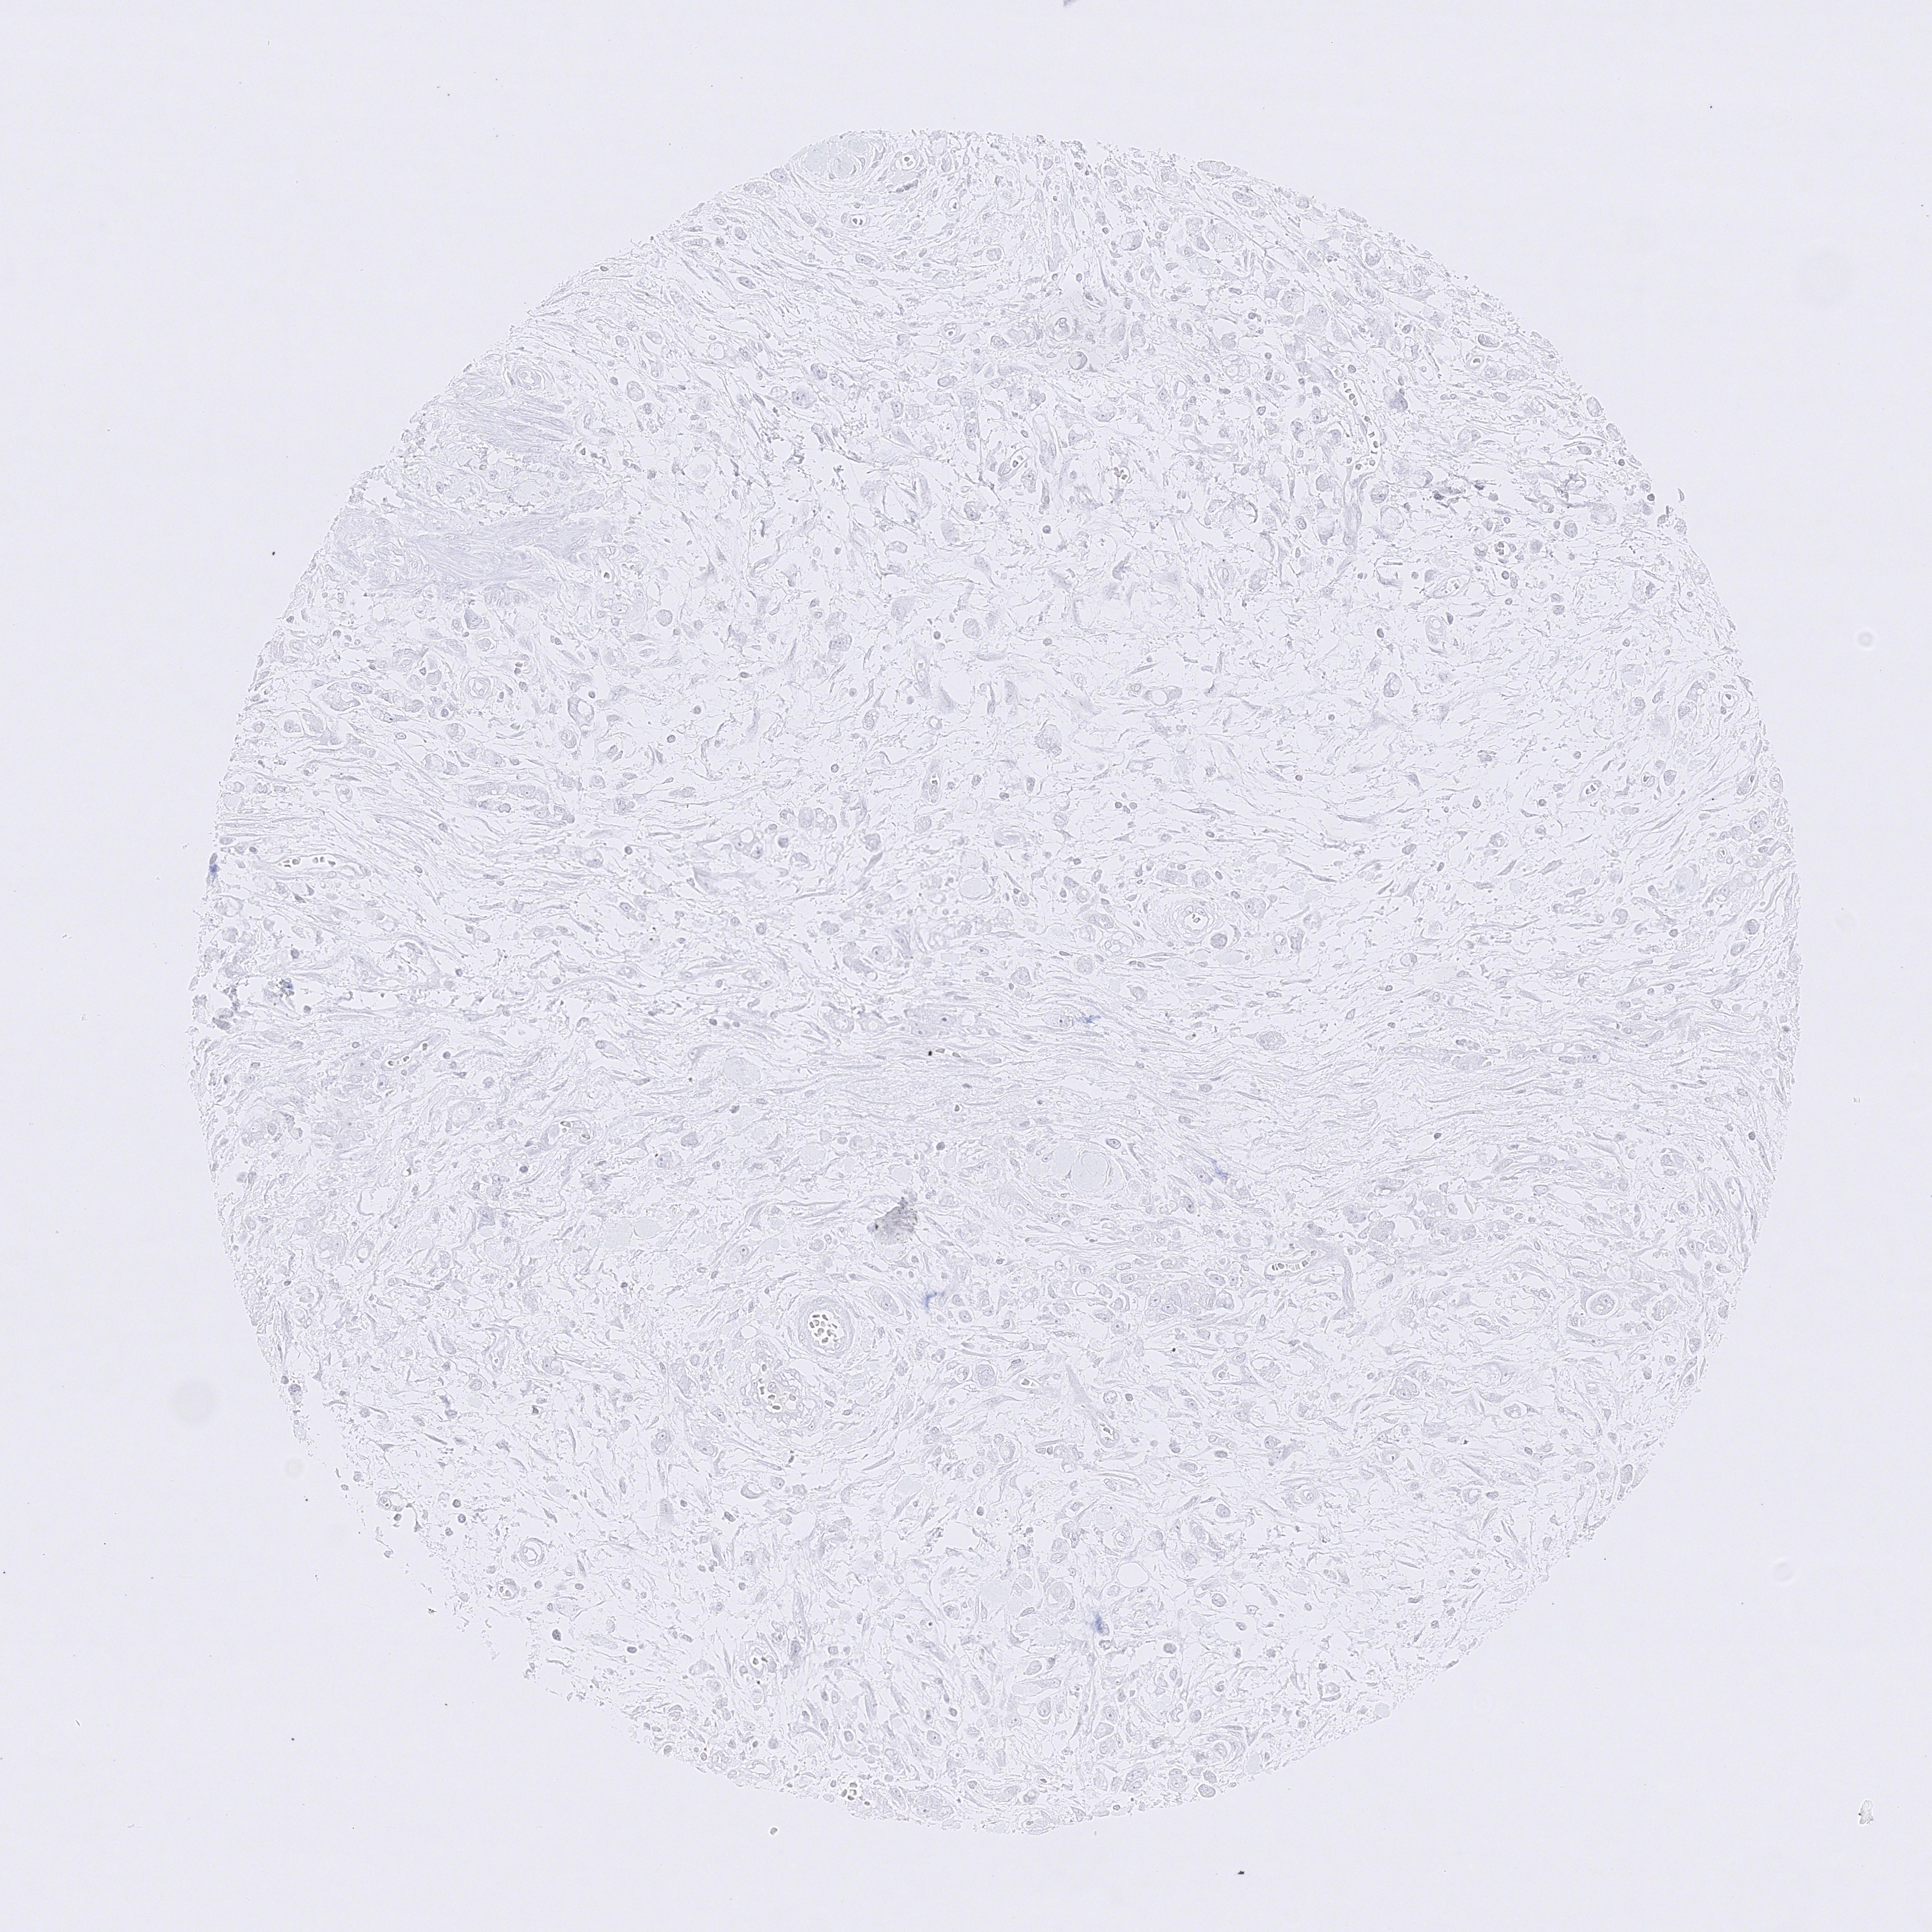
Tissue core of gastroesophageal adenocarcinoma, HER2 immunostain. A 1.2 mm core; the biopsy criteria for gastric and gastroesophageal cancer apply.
HER2 IHC score 0, negative.